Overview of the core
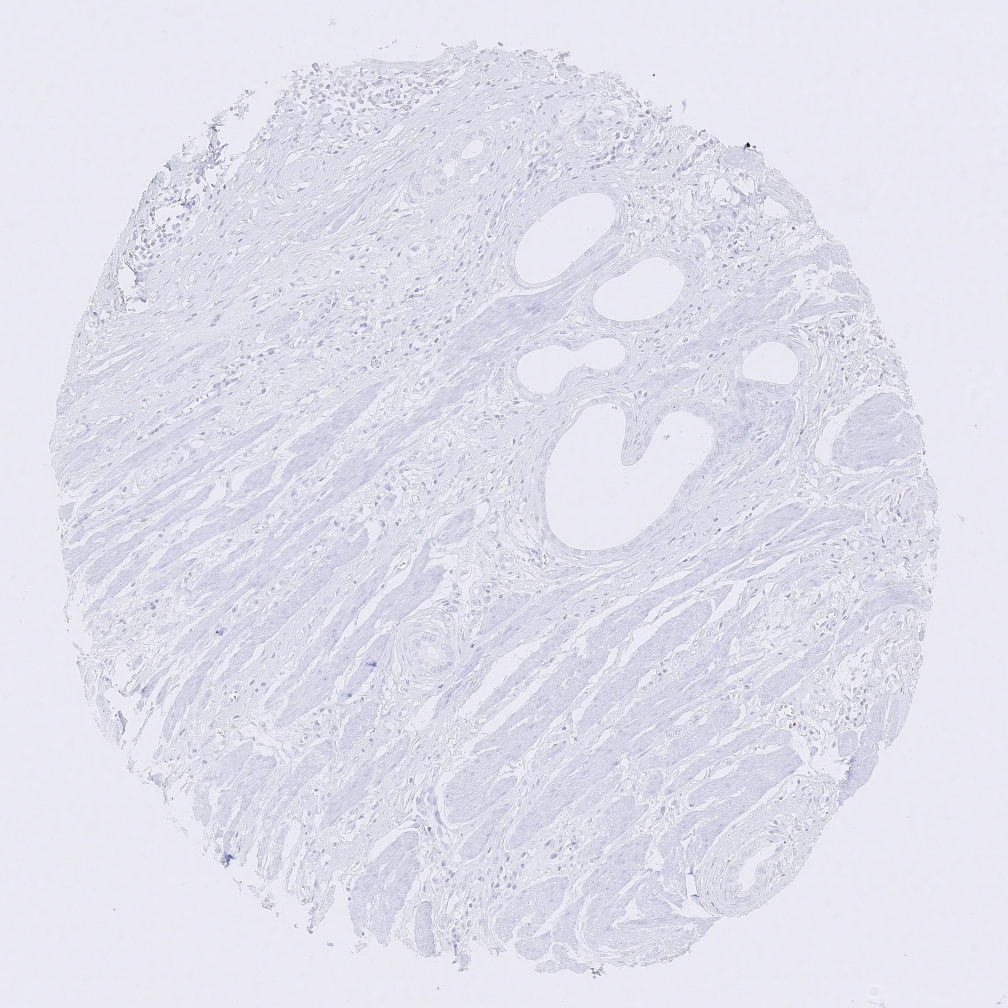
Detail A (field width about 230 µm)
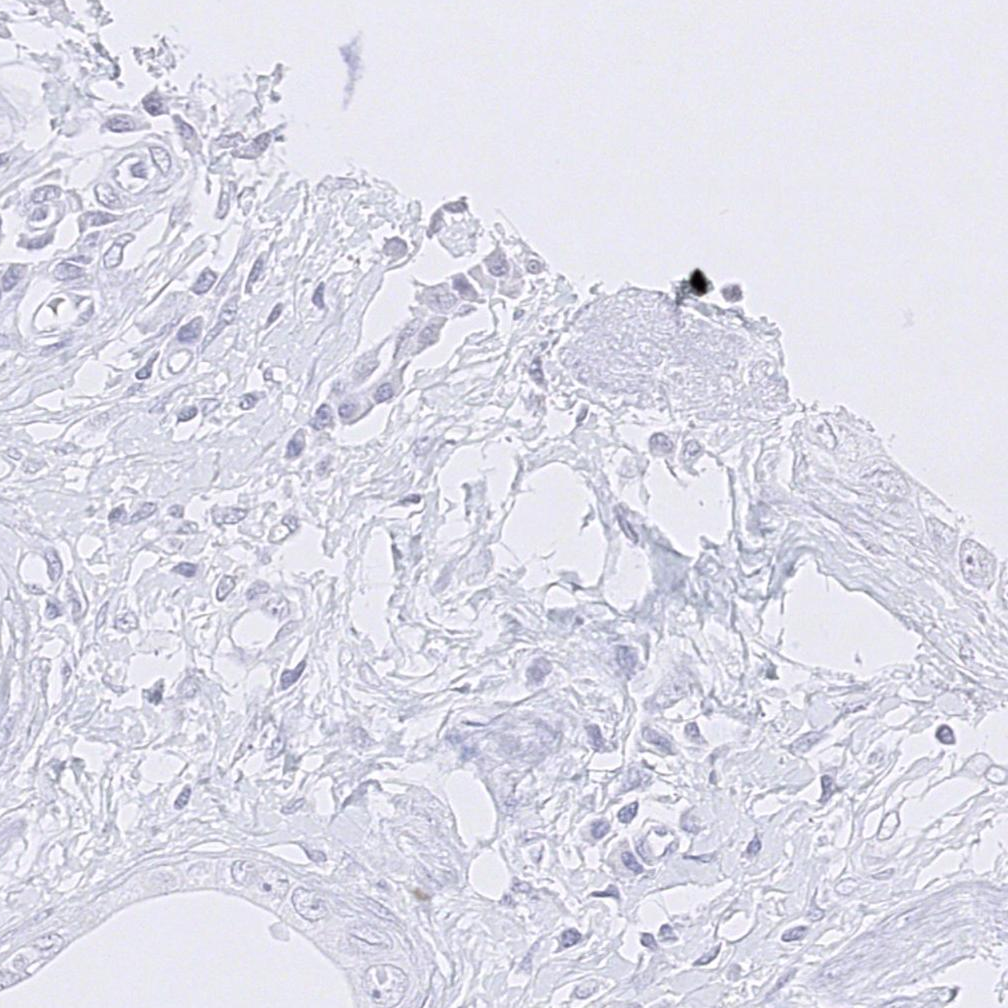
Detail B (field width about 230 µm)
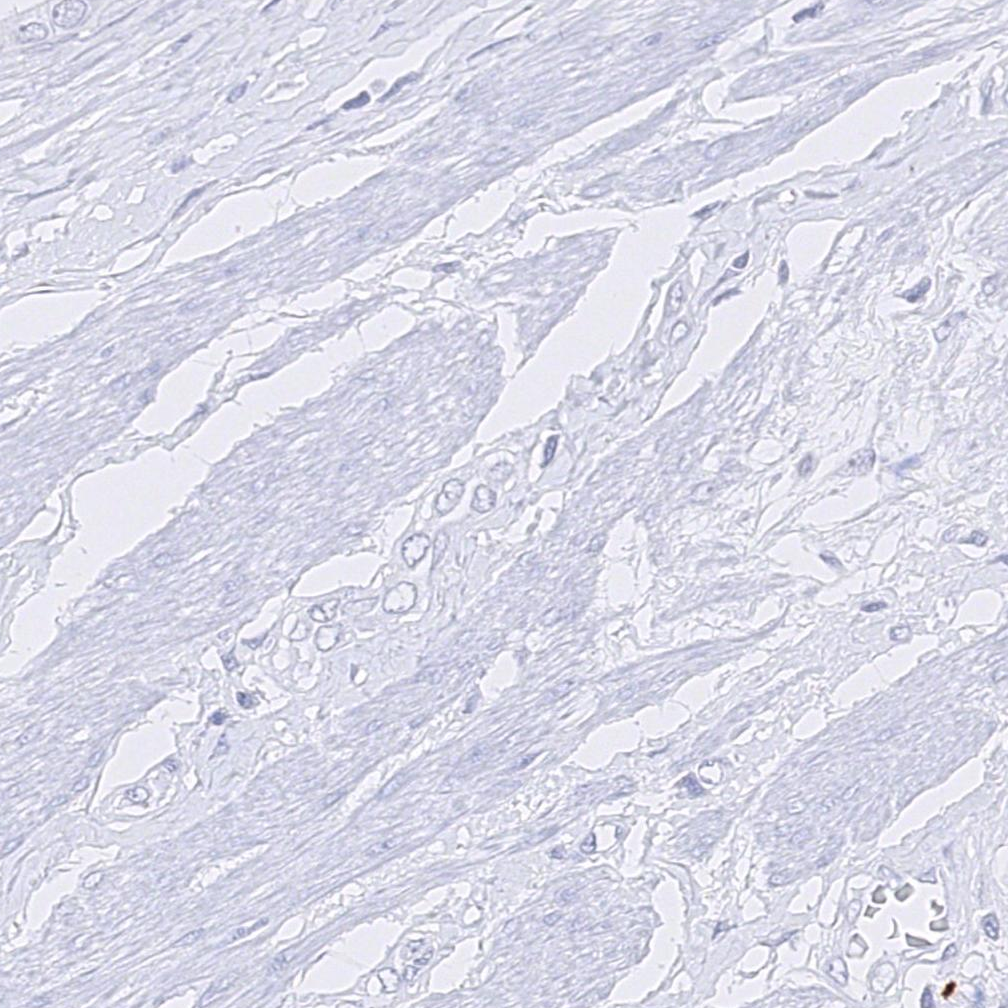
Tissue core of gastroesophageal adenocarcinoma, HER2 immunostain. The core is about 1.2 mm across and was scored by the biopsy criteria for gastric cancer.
HER2 score: 0
Interpretation: negative